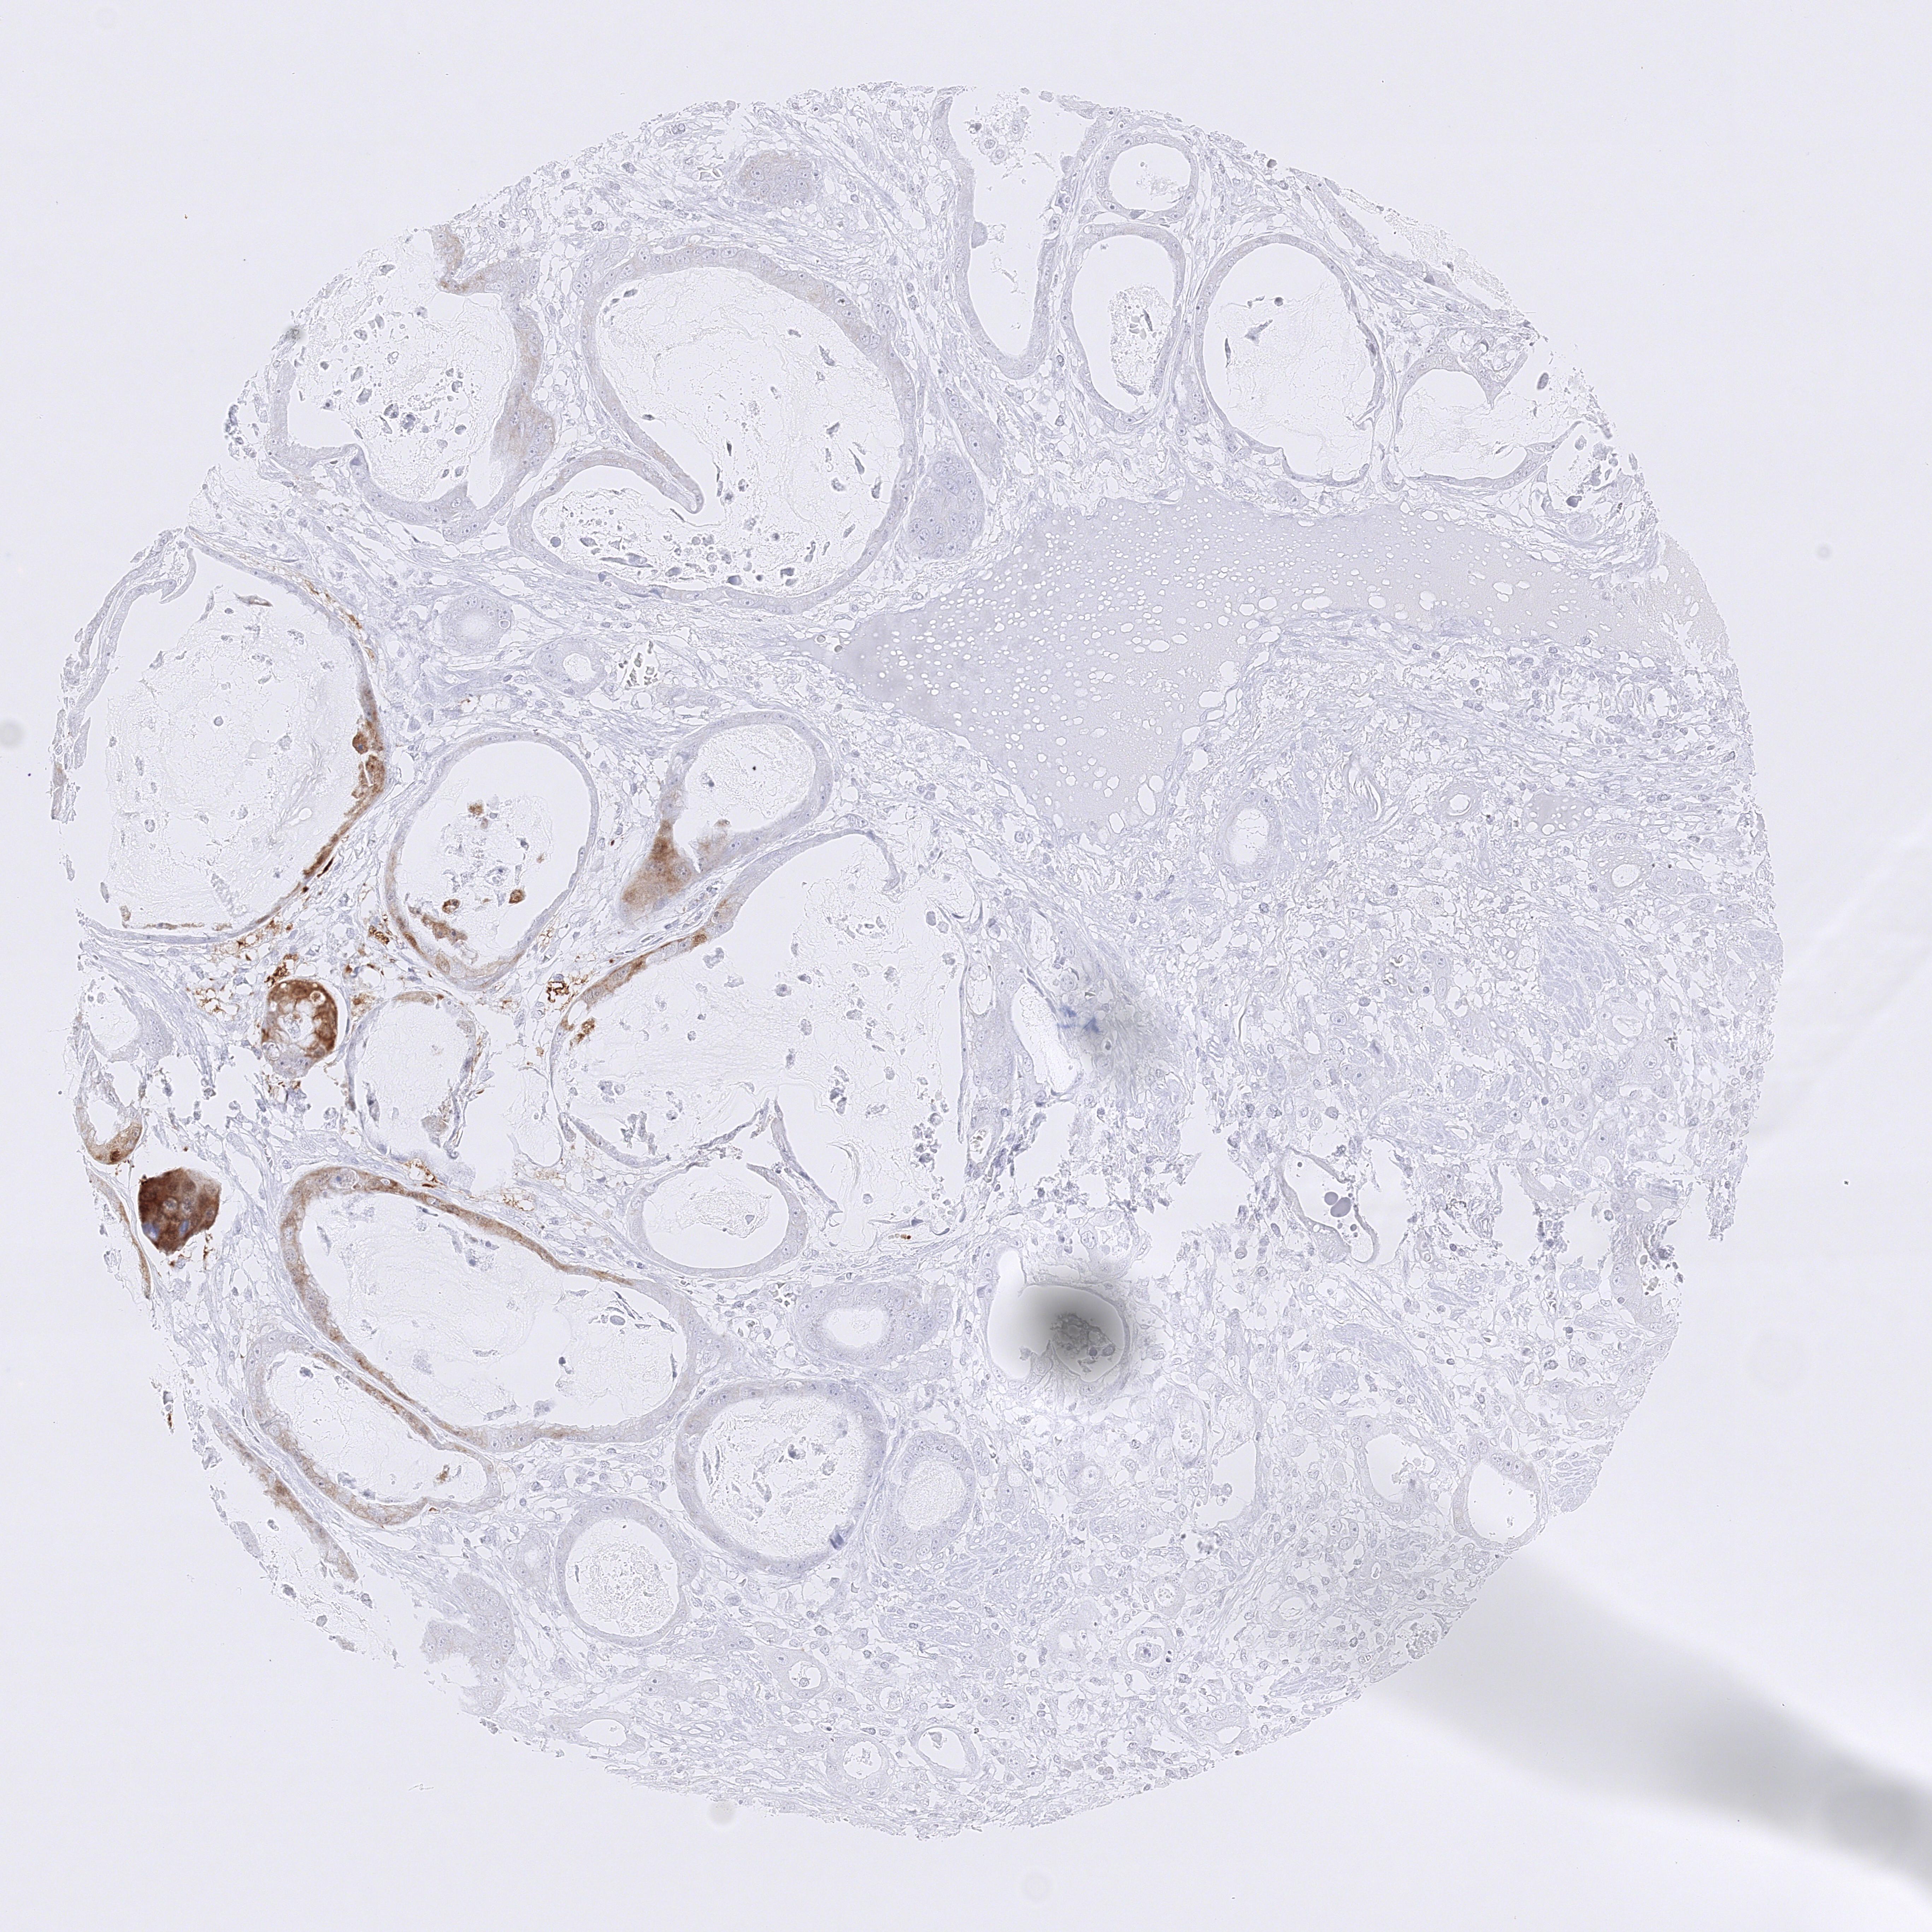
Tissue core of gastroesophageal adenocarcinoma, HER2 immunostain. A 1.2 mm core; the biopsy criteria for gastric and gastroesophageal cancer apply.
HER2 IHC score: 0
Interpretation: negative